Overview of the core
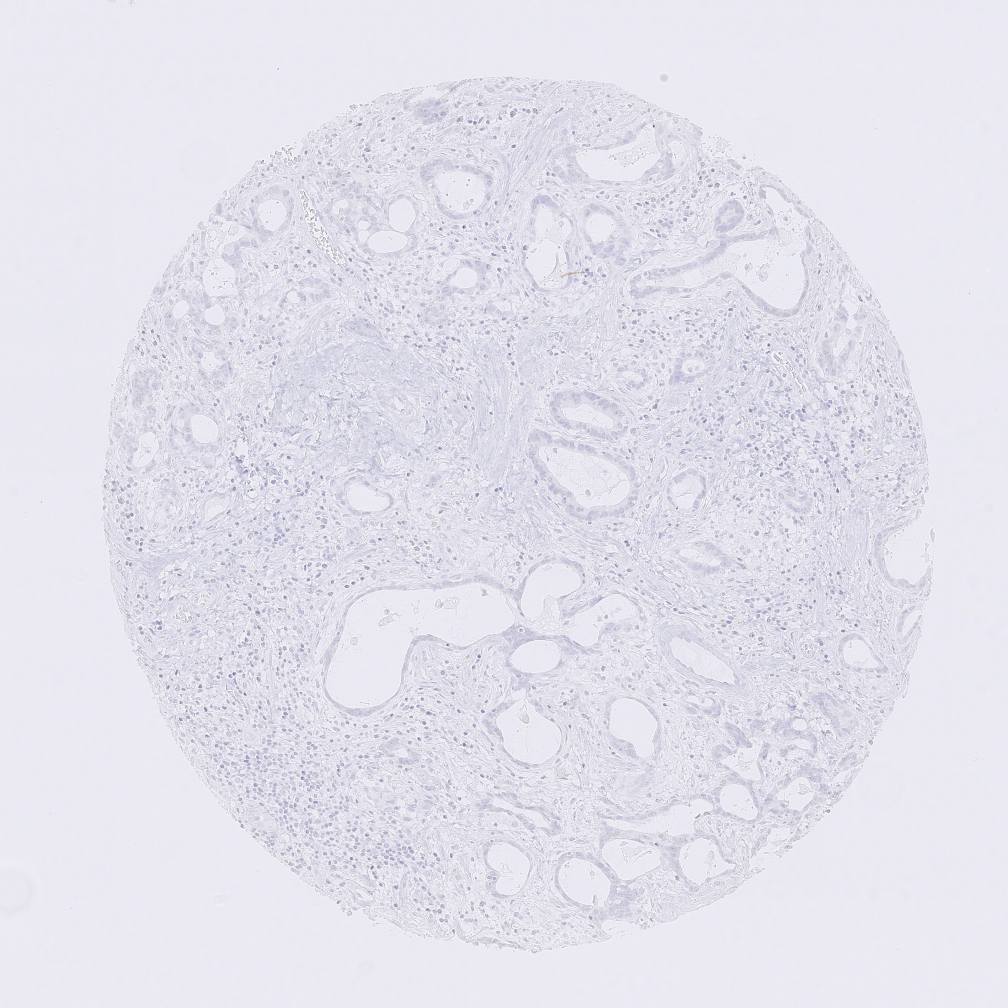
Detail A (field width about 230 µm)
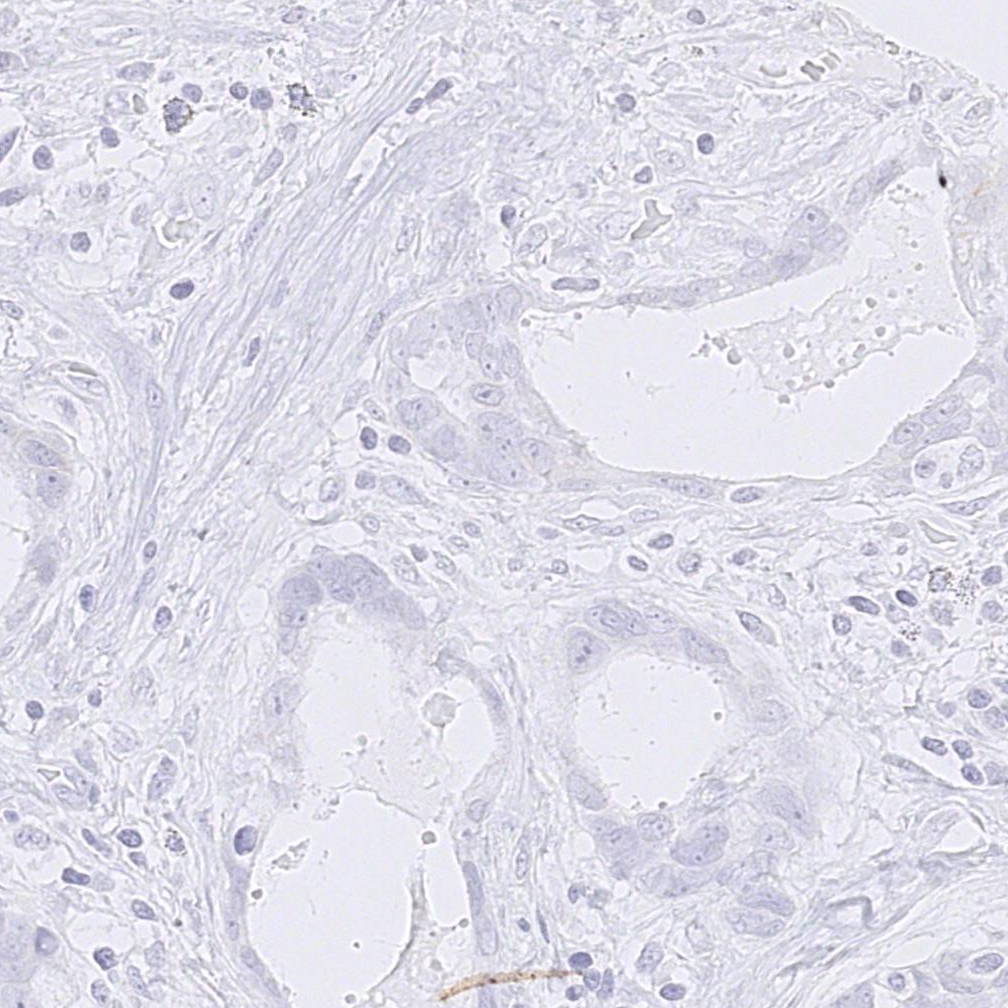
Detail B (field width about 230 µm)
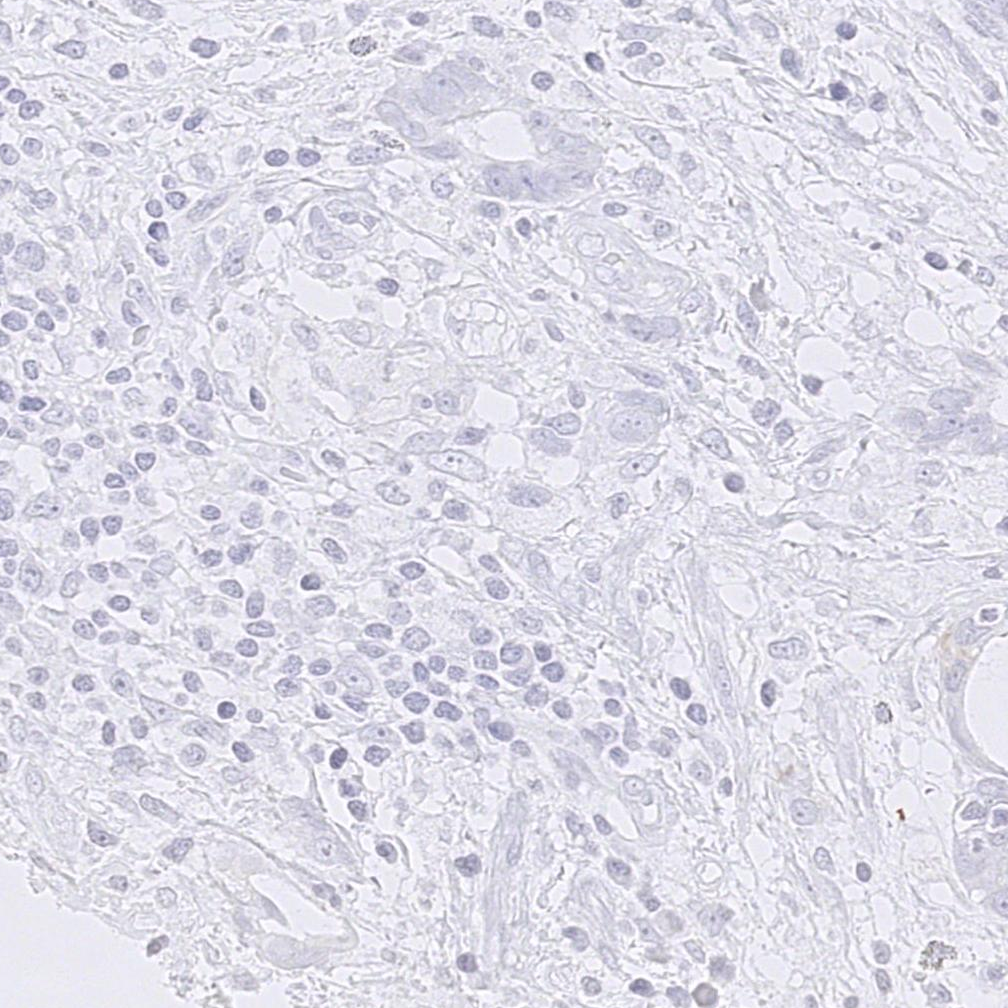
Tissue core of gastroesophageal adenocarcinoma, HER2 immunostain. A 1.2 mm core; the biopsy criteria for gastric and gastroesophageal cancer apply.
HER2 score 0, defined as no membrane staining, or staining in fewer than 5 tumor cells. The result is negative.